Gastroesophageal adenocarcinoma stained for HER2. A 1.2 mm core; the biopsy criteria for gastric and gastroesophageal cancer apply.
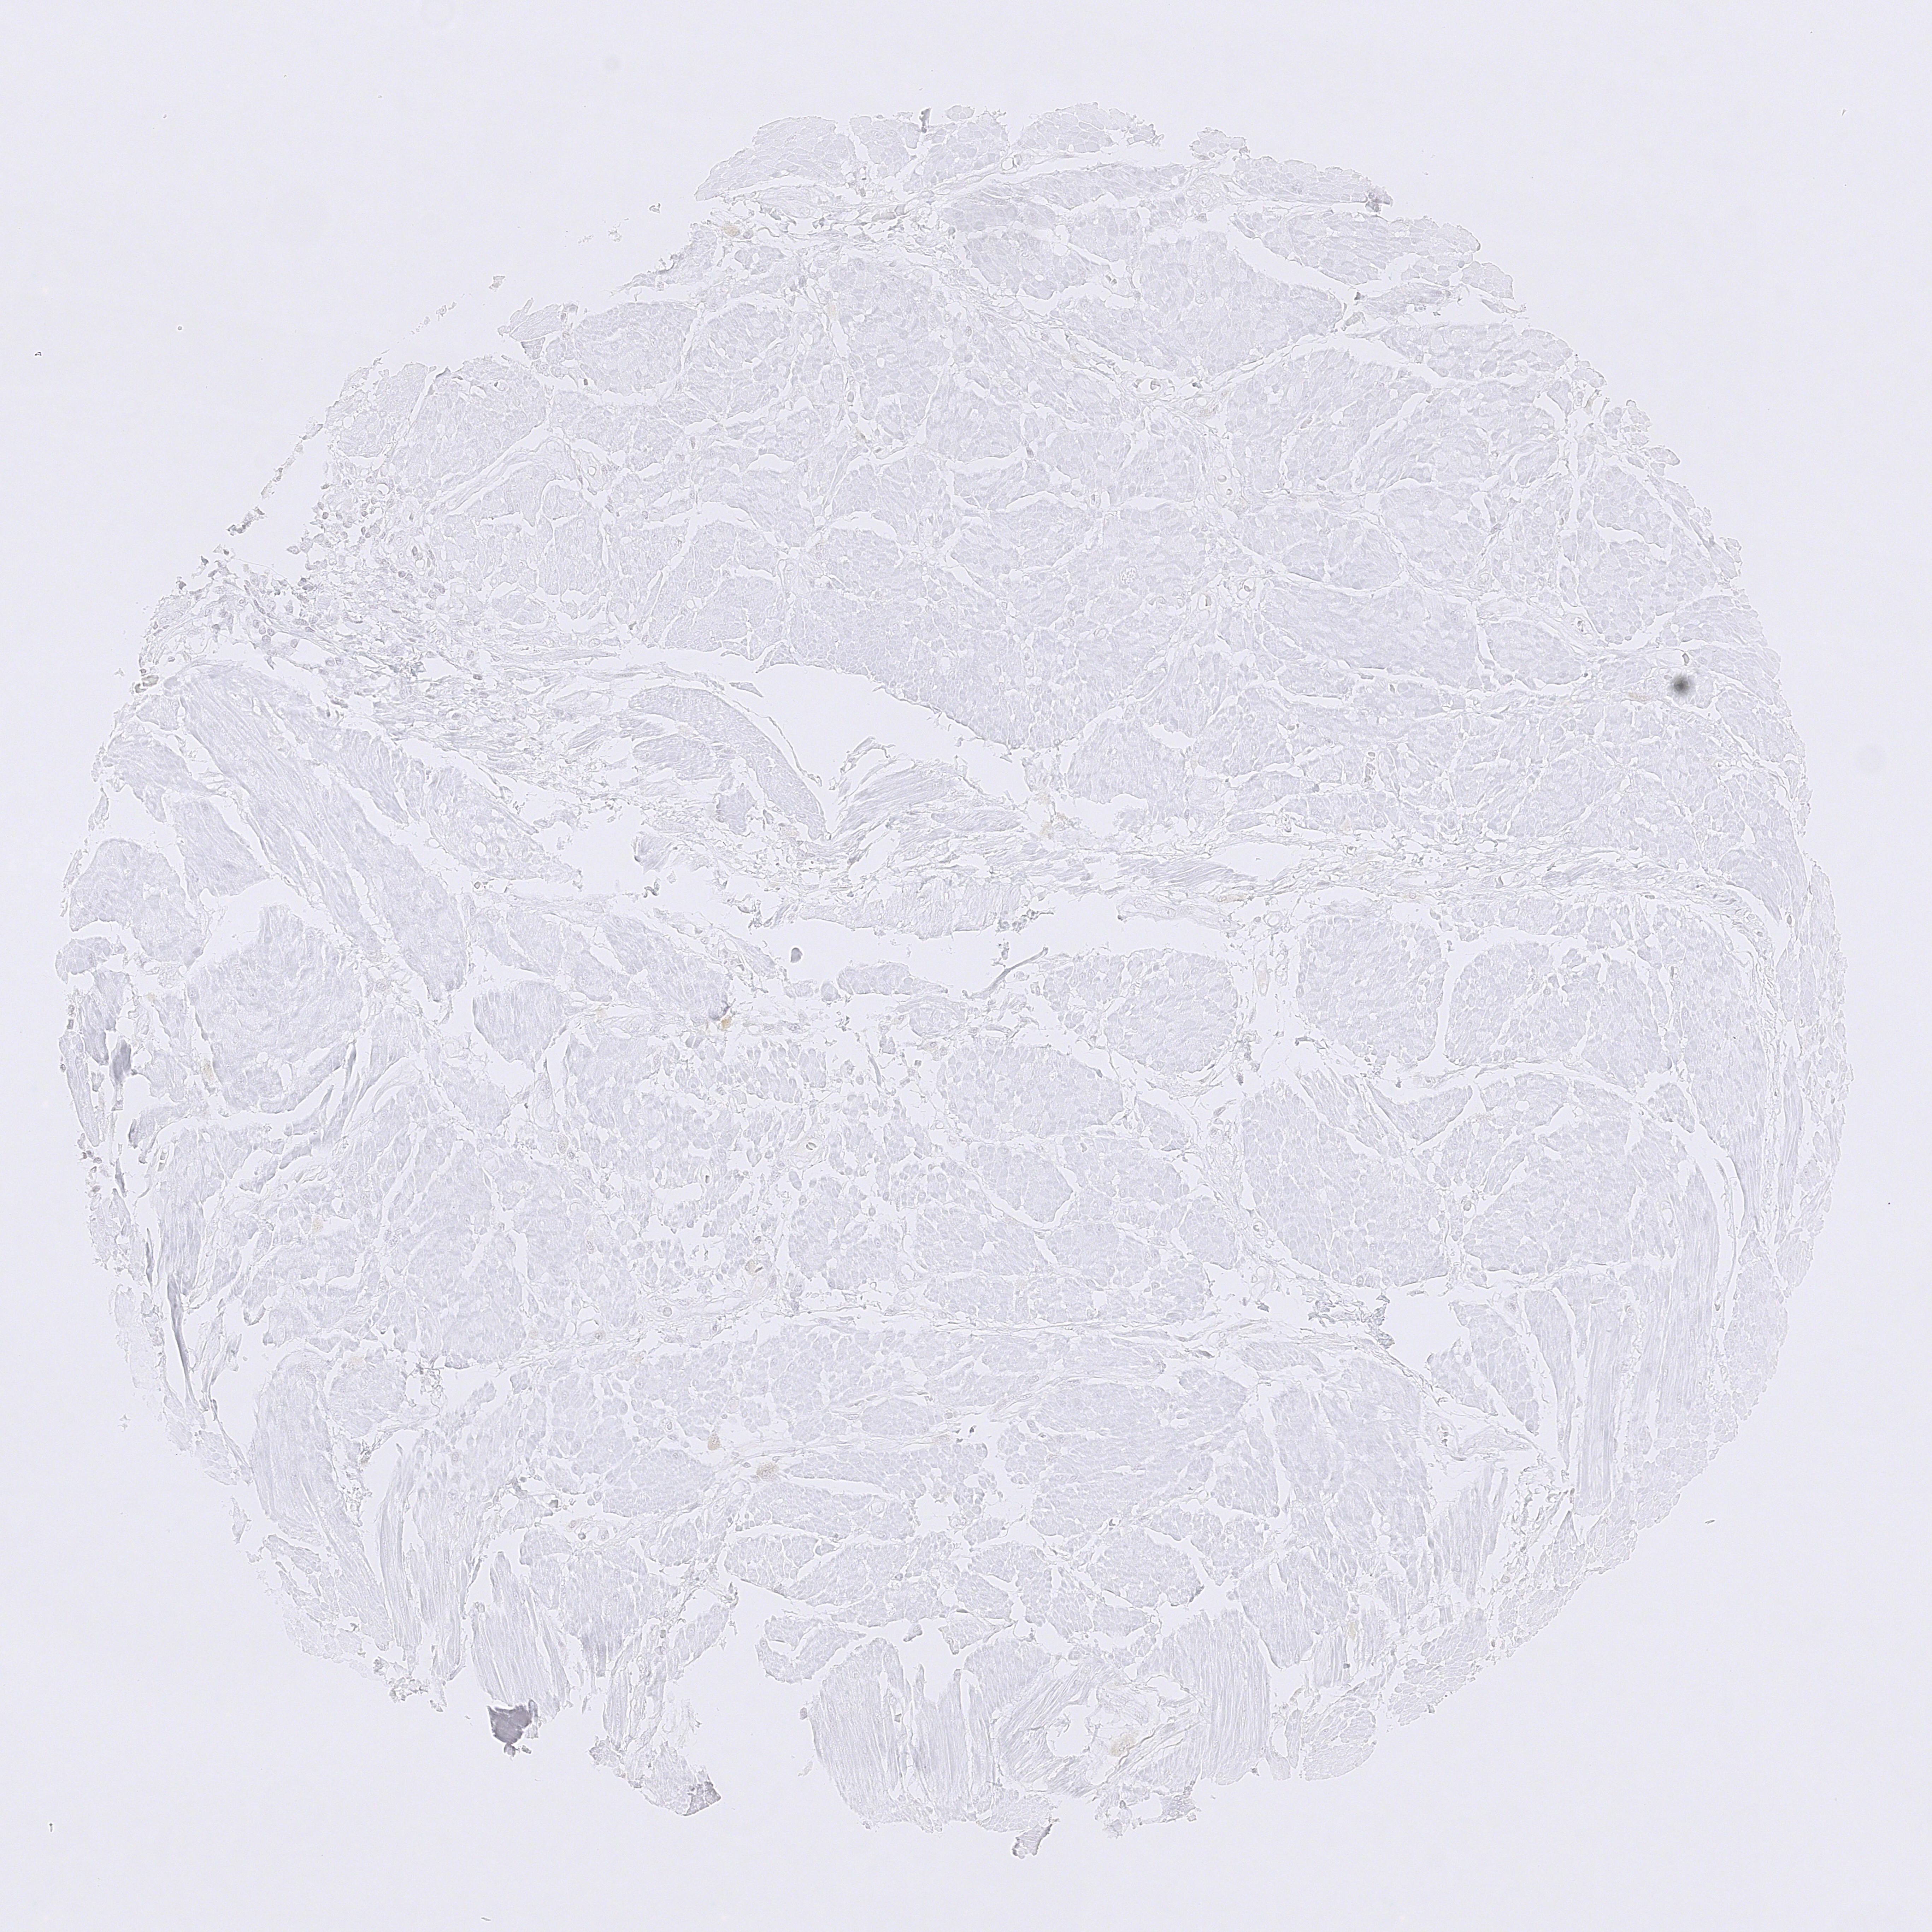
HER2 score: 0
Interpretation: negative